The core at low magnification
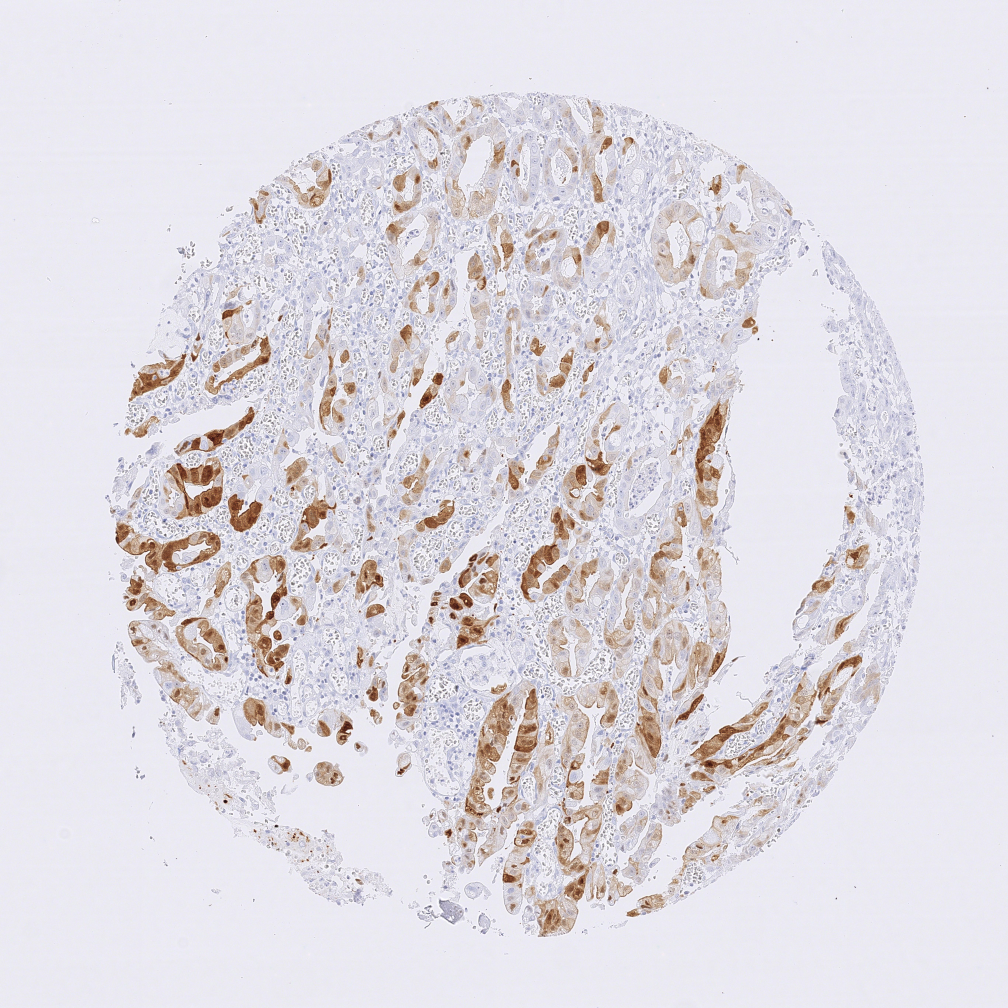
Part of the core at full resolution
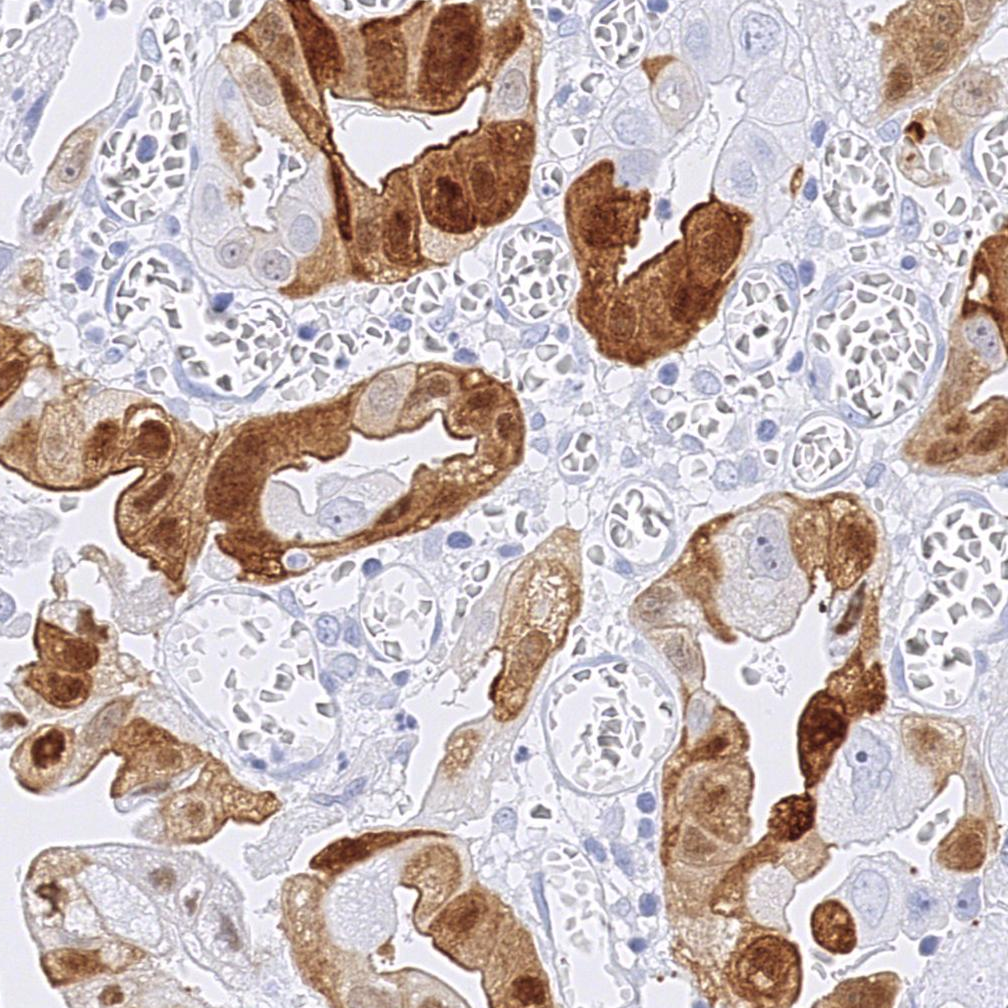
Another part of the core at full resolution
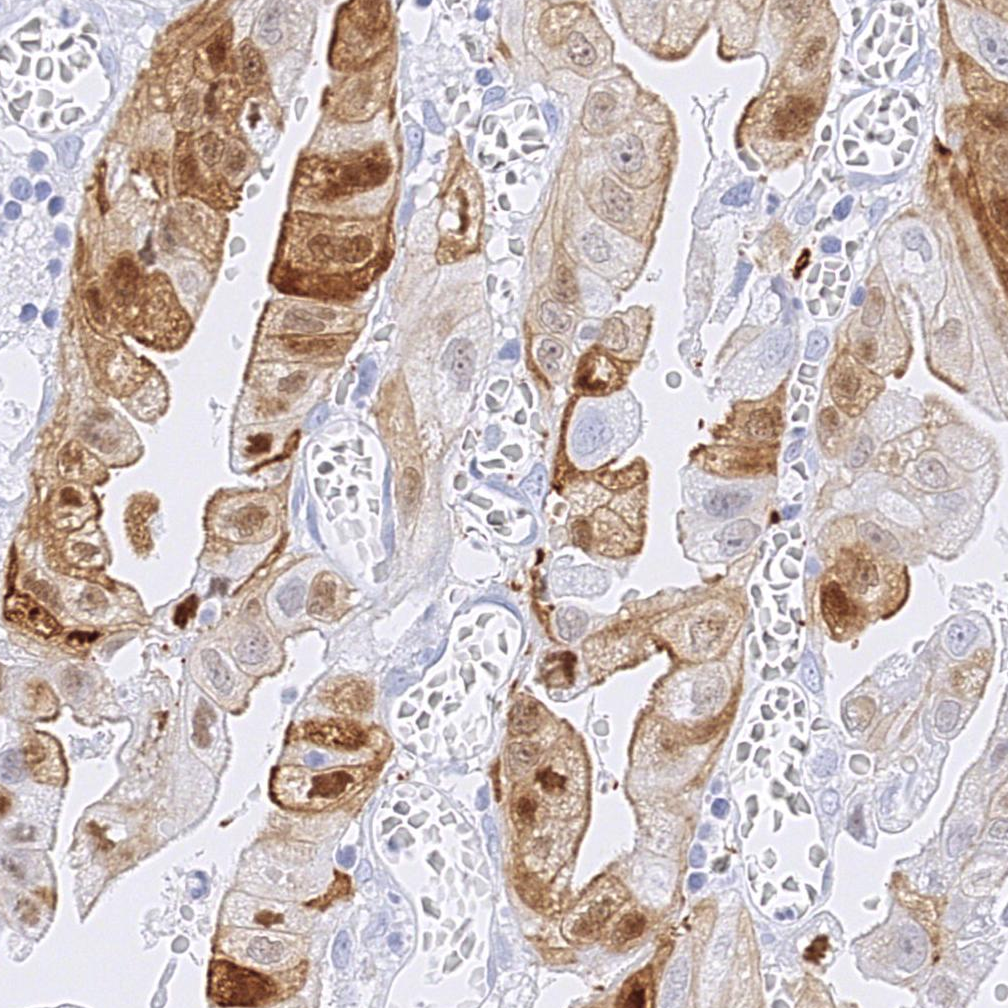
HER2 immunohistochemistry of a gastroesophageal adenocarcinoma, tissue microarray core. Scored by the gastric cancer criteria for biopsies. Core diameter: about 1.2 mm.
HER2 IHC score: 2+
Interpretation: equivocal. In situ hybridization is needed.
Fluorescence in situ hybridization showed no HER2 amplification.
IHC 2+ with this result gives a final HER2 status of negative.